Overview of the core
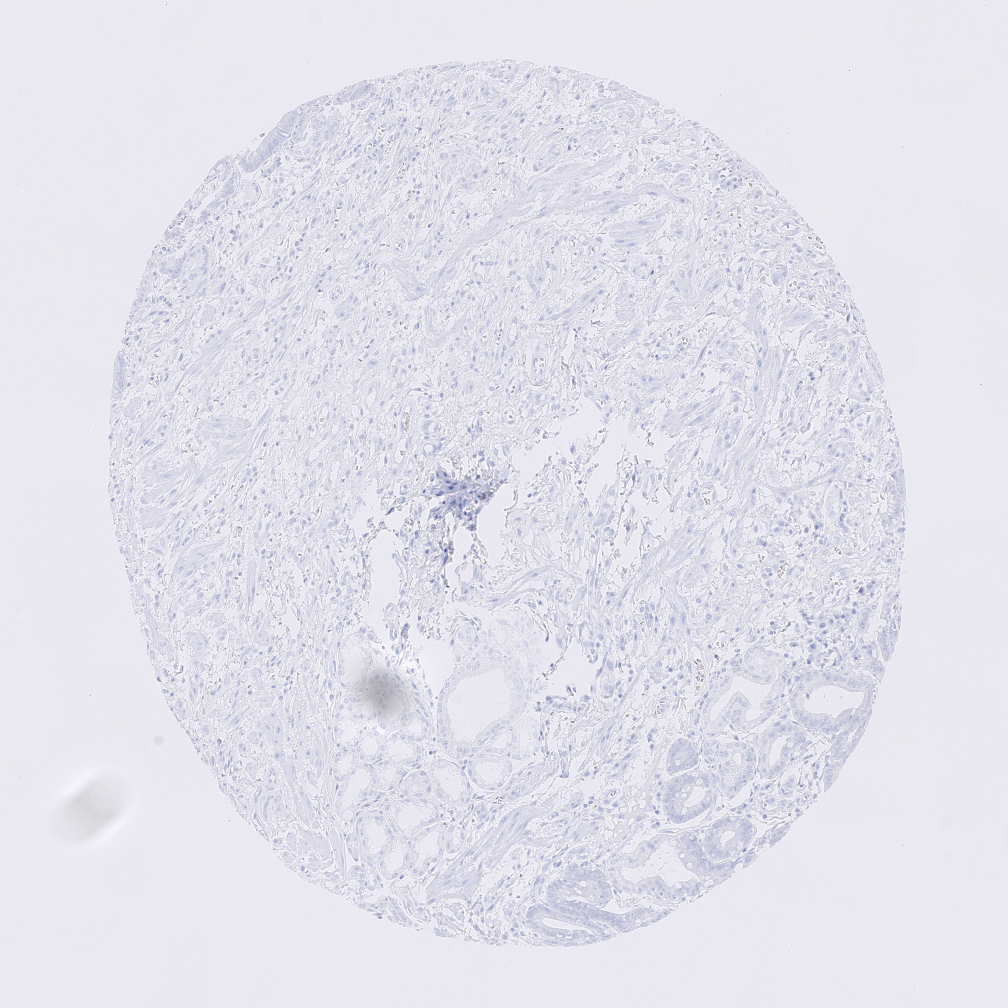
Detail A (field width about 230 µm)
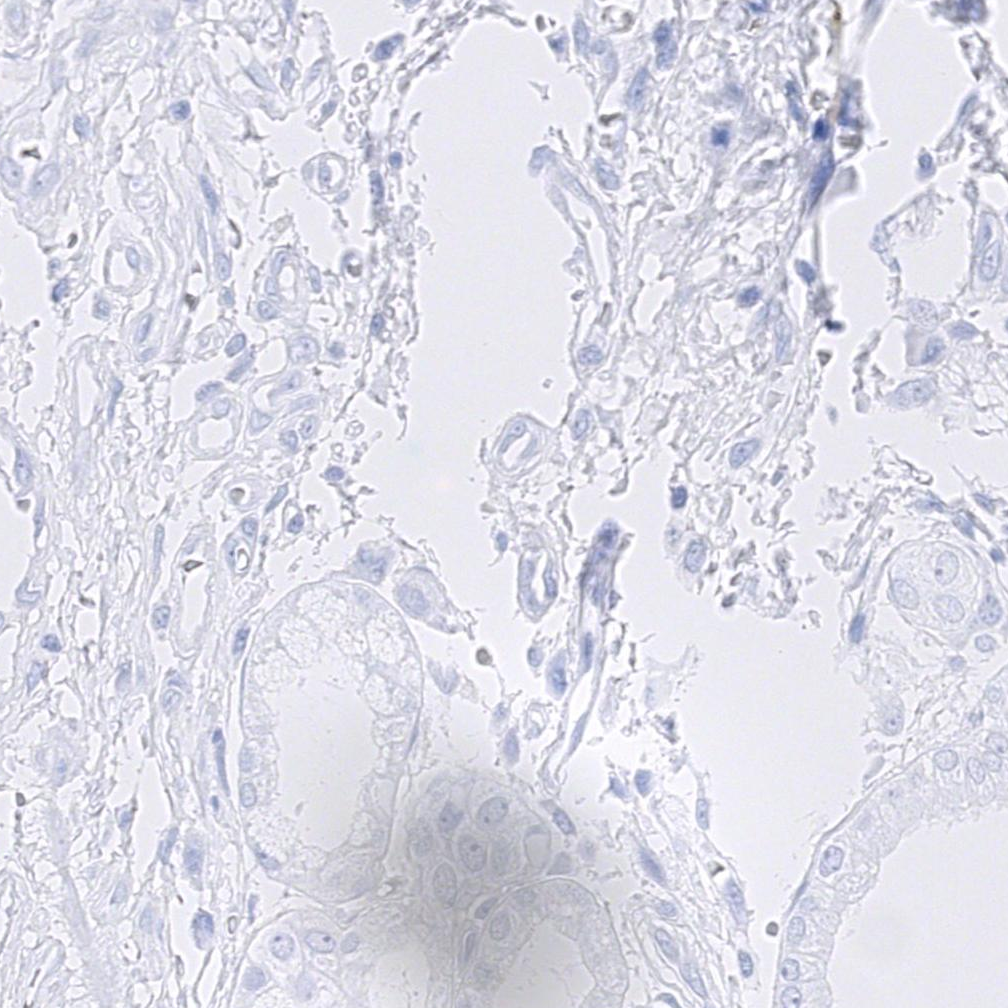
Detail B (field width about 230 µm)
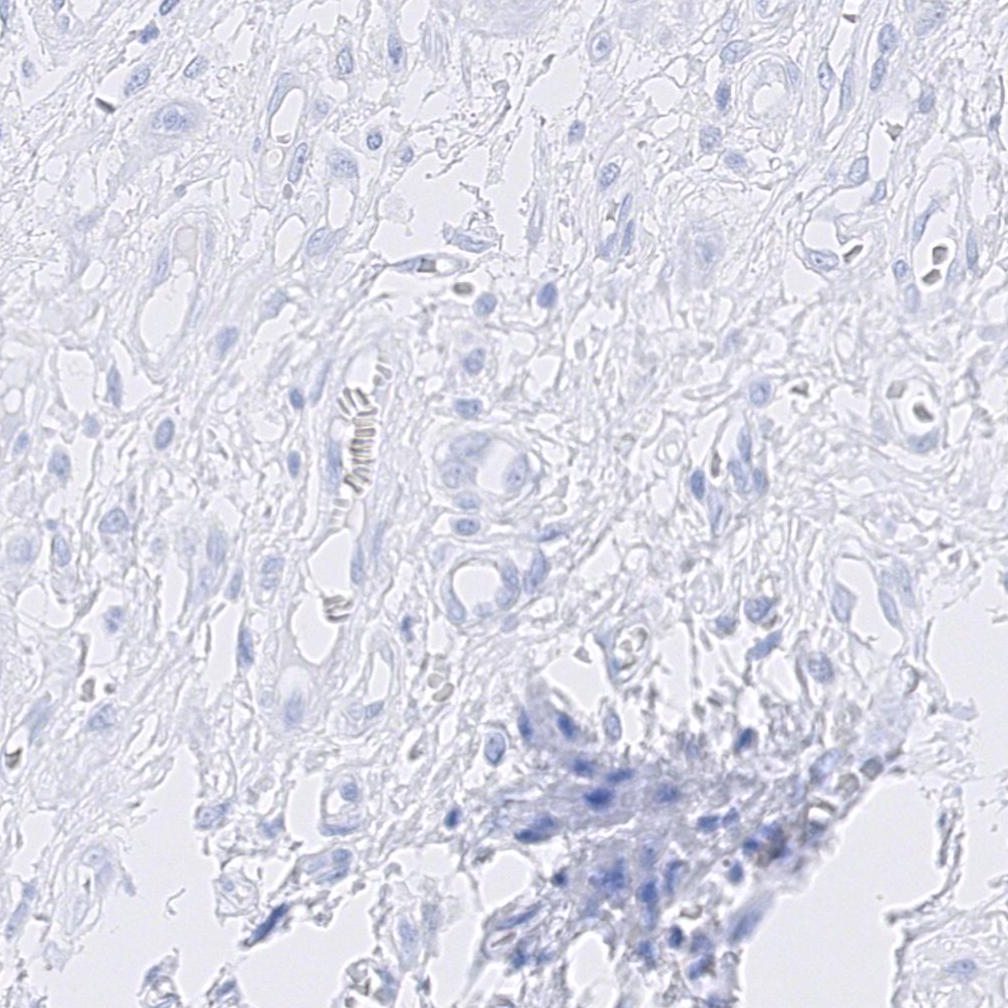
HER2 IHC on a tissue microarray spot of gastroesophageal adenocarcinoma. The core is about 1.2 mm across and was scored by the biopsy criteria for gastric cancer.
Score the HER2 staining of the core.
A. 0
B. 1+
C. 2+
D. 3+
A. 0